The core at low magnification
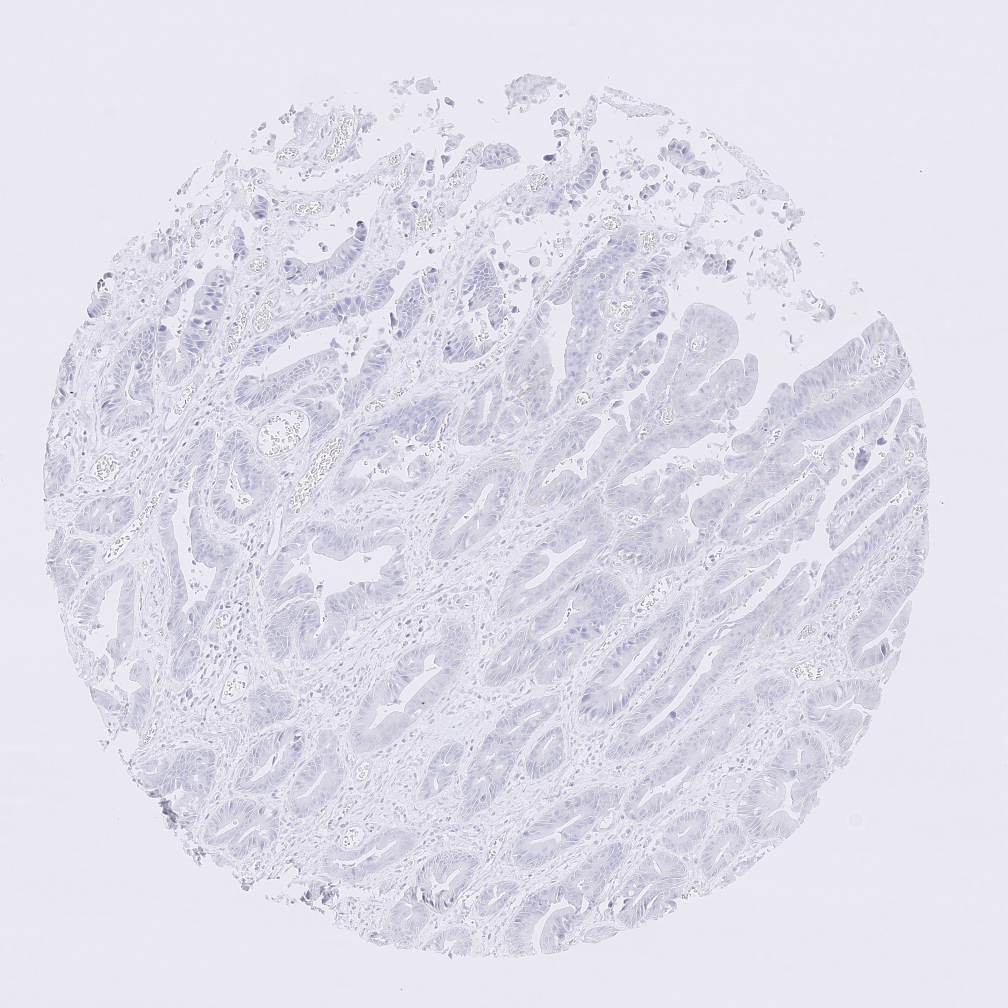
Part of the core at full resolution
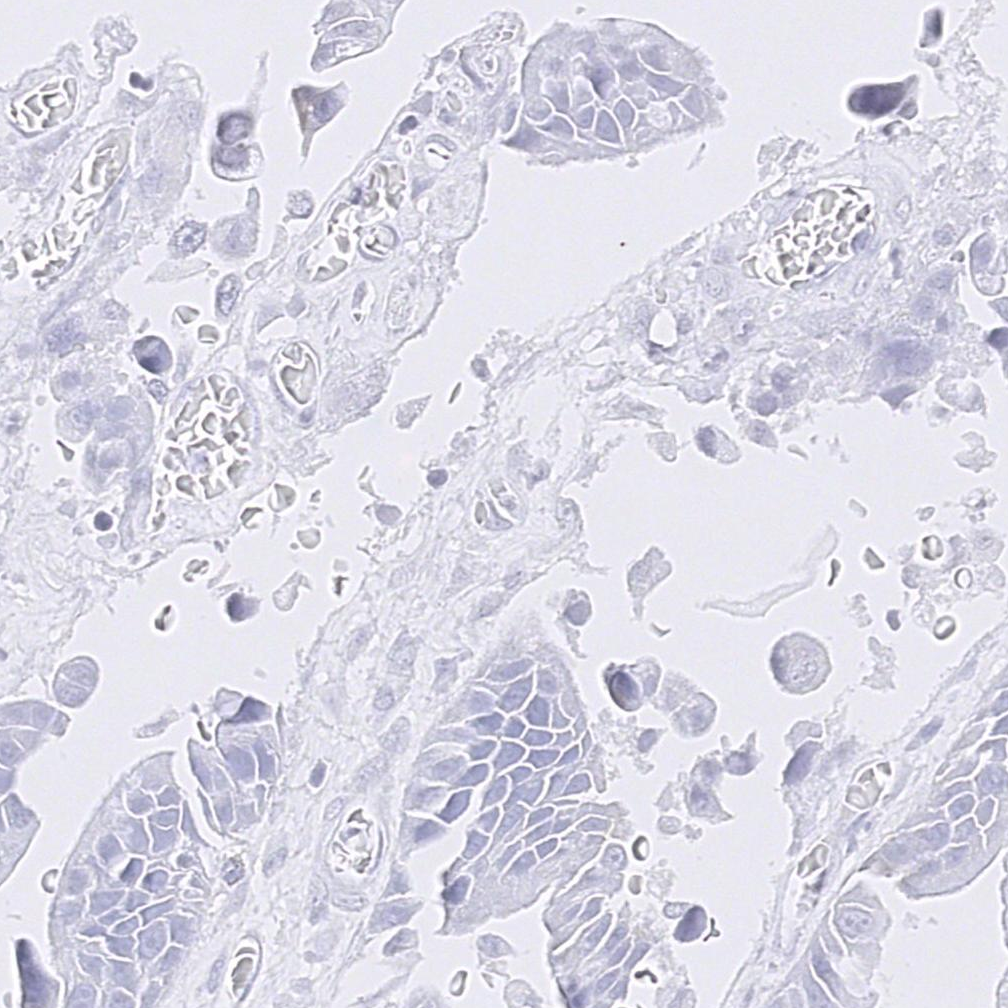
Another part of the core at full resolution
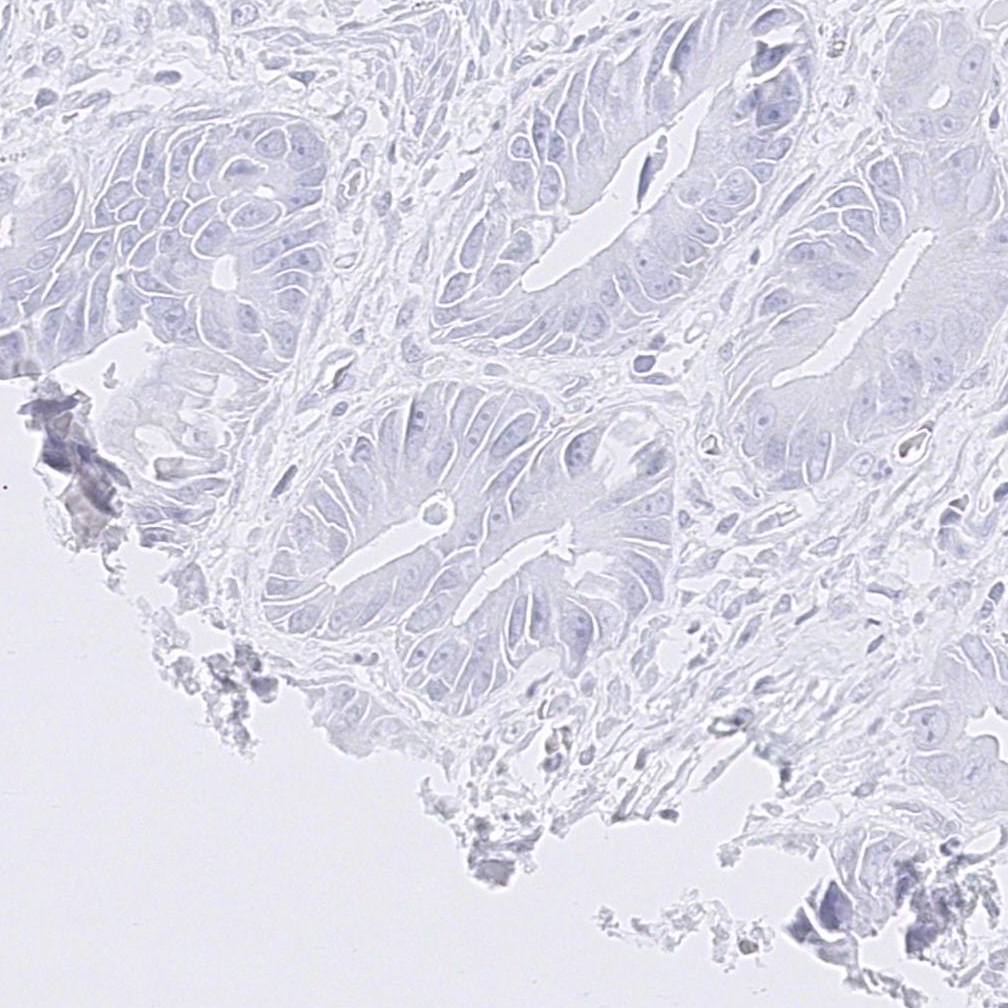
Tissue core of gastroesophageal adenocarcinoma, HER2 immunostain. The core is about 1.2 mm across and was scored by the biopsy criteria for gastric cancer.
{"her2_score": "0", "interpretation": "negative"}